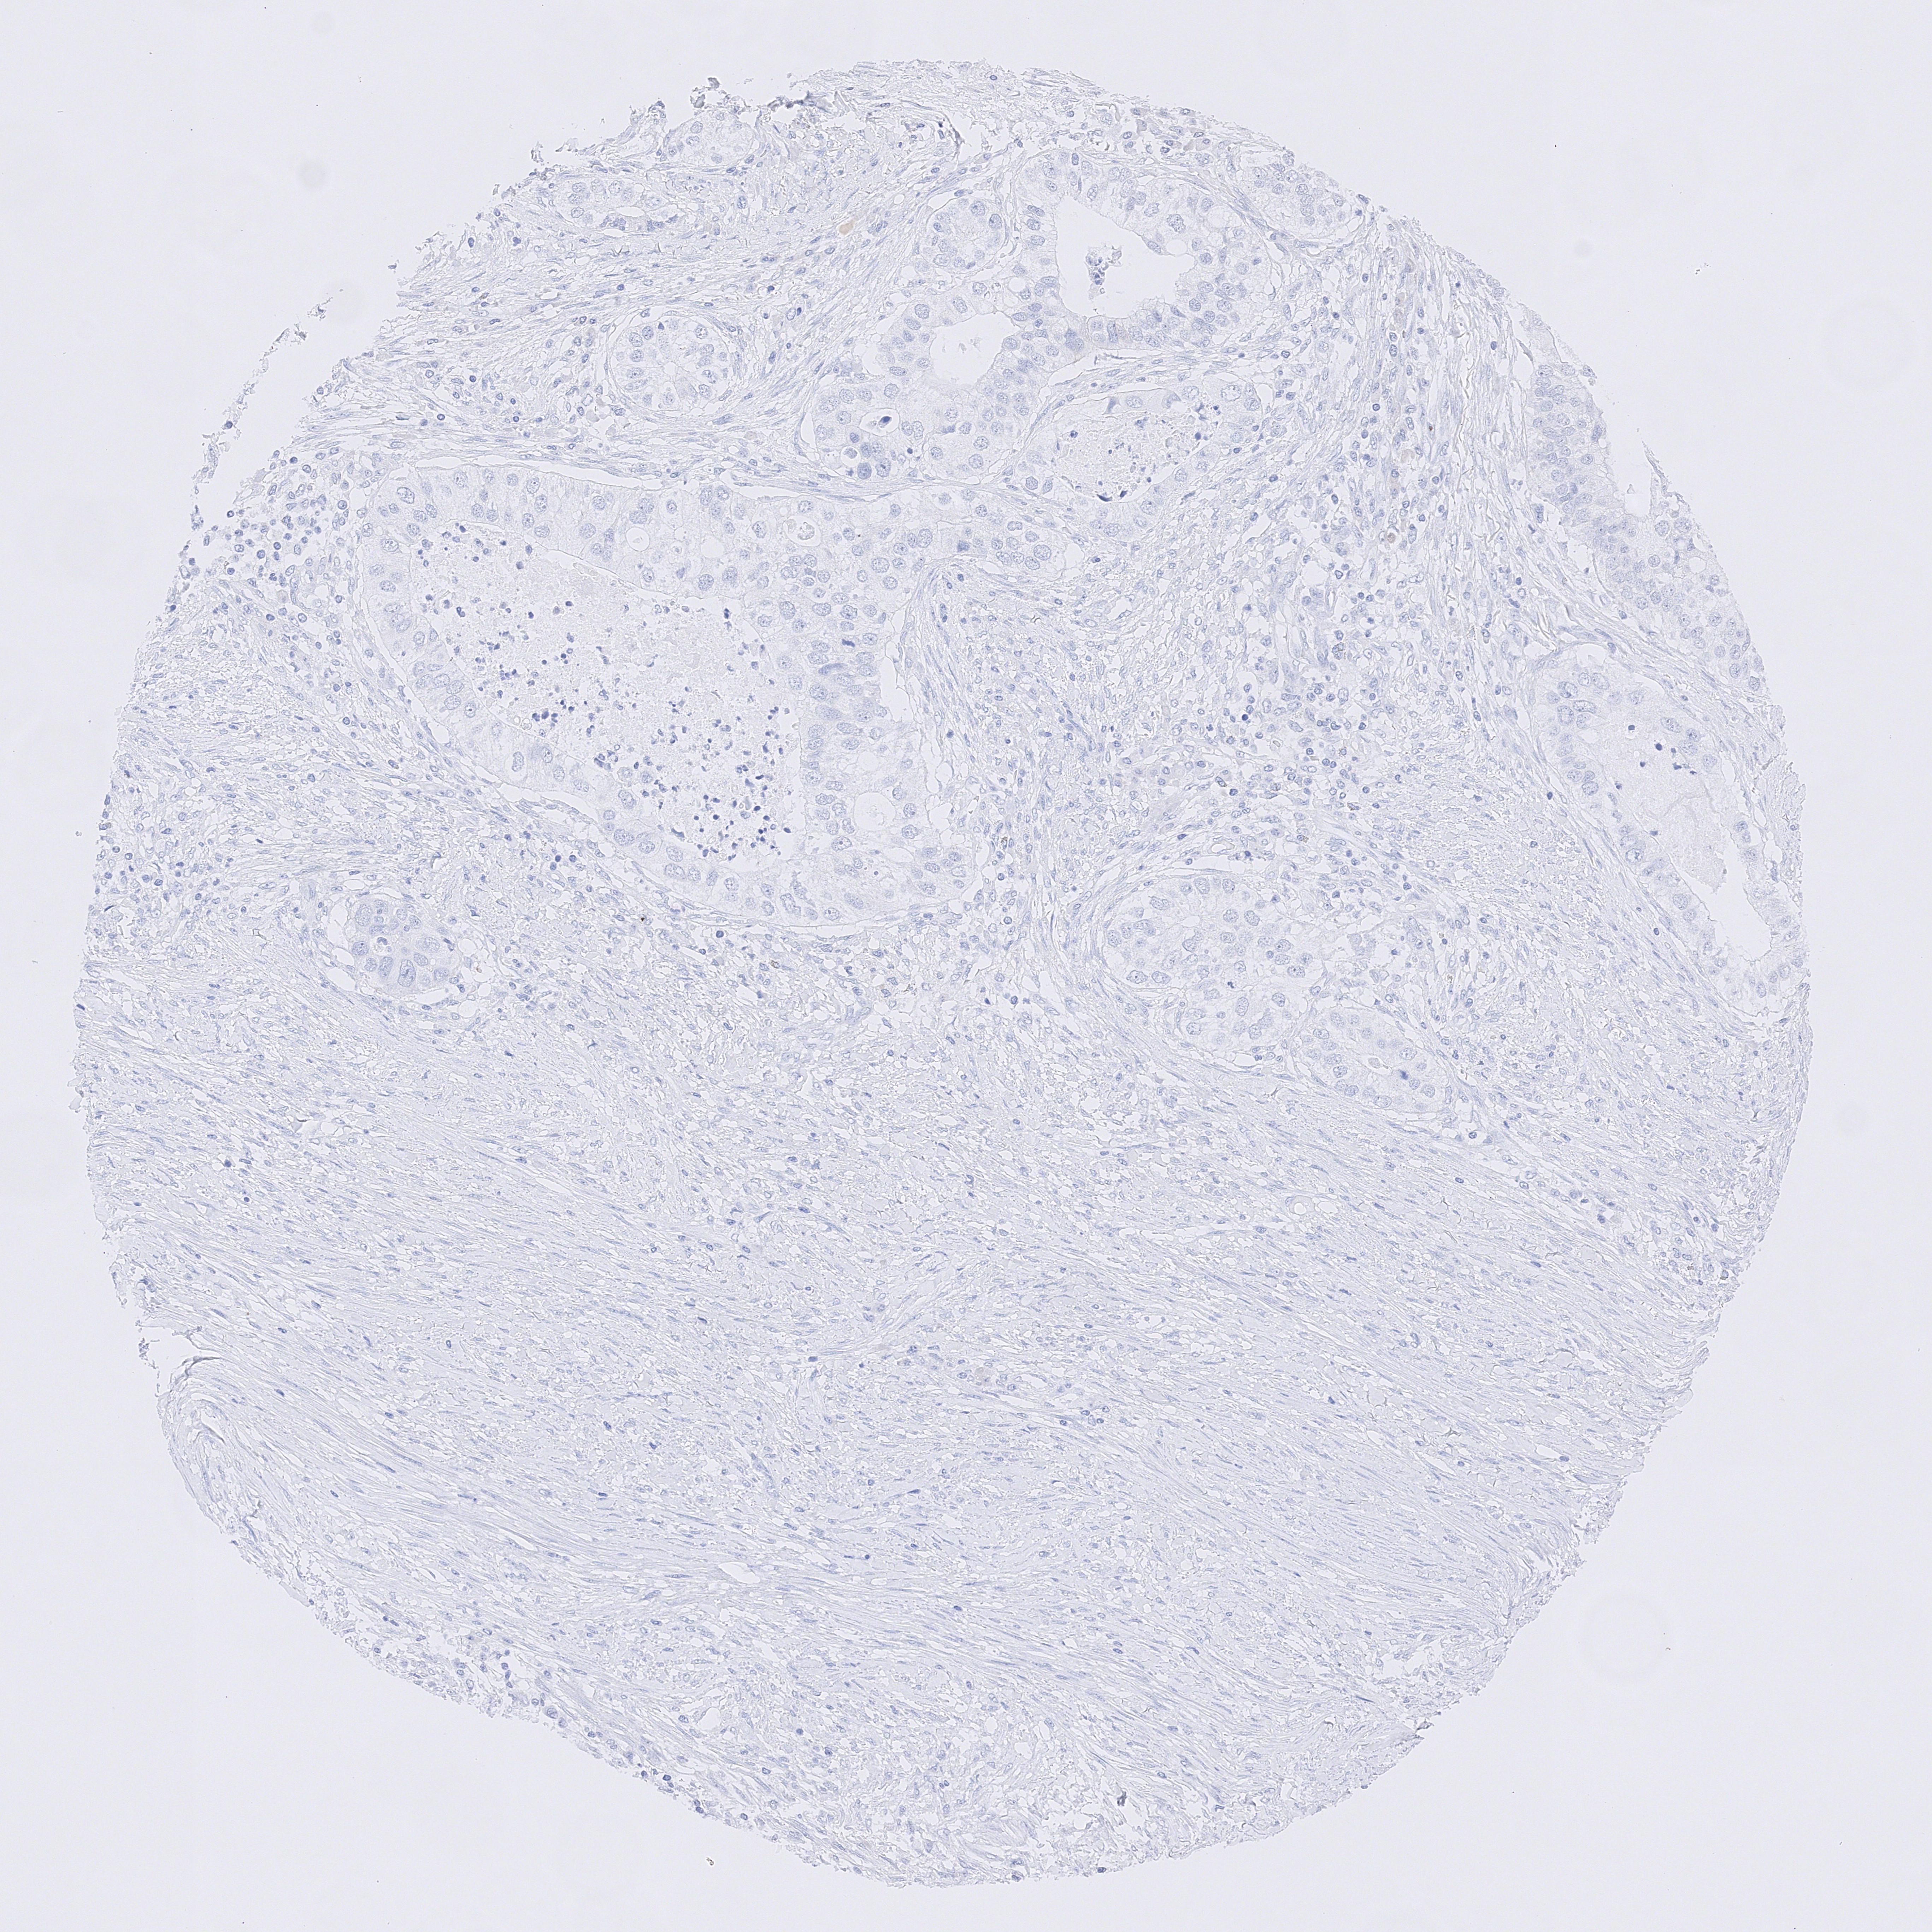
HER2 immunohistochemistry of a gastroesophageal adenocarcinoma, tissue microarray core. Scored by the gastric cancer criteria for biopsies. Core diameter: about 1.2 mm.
HER2 status: negative